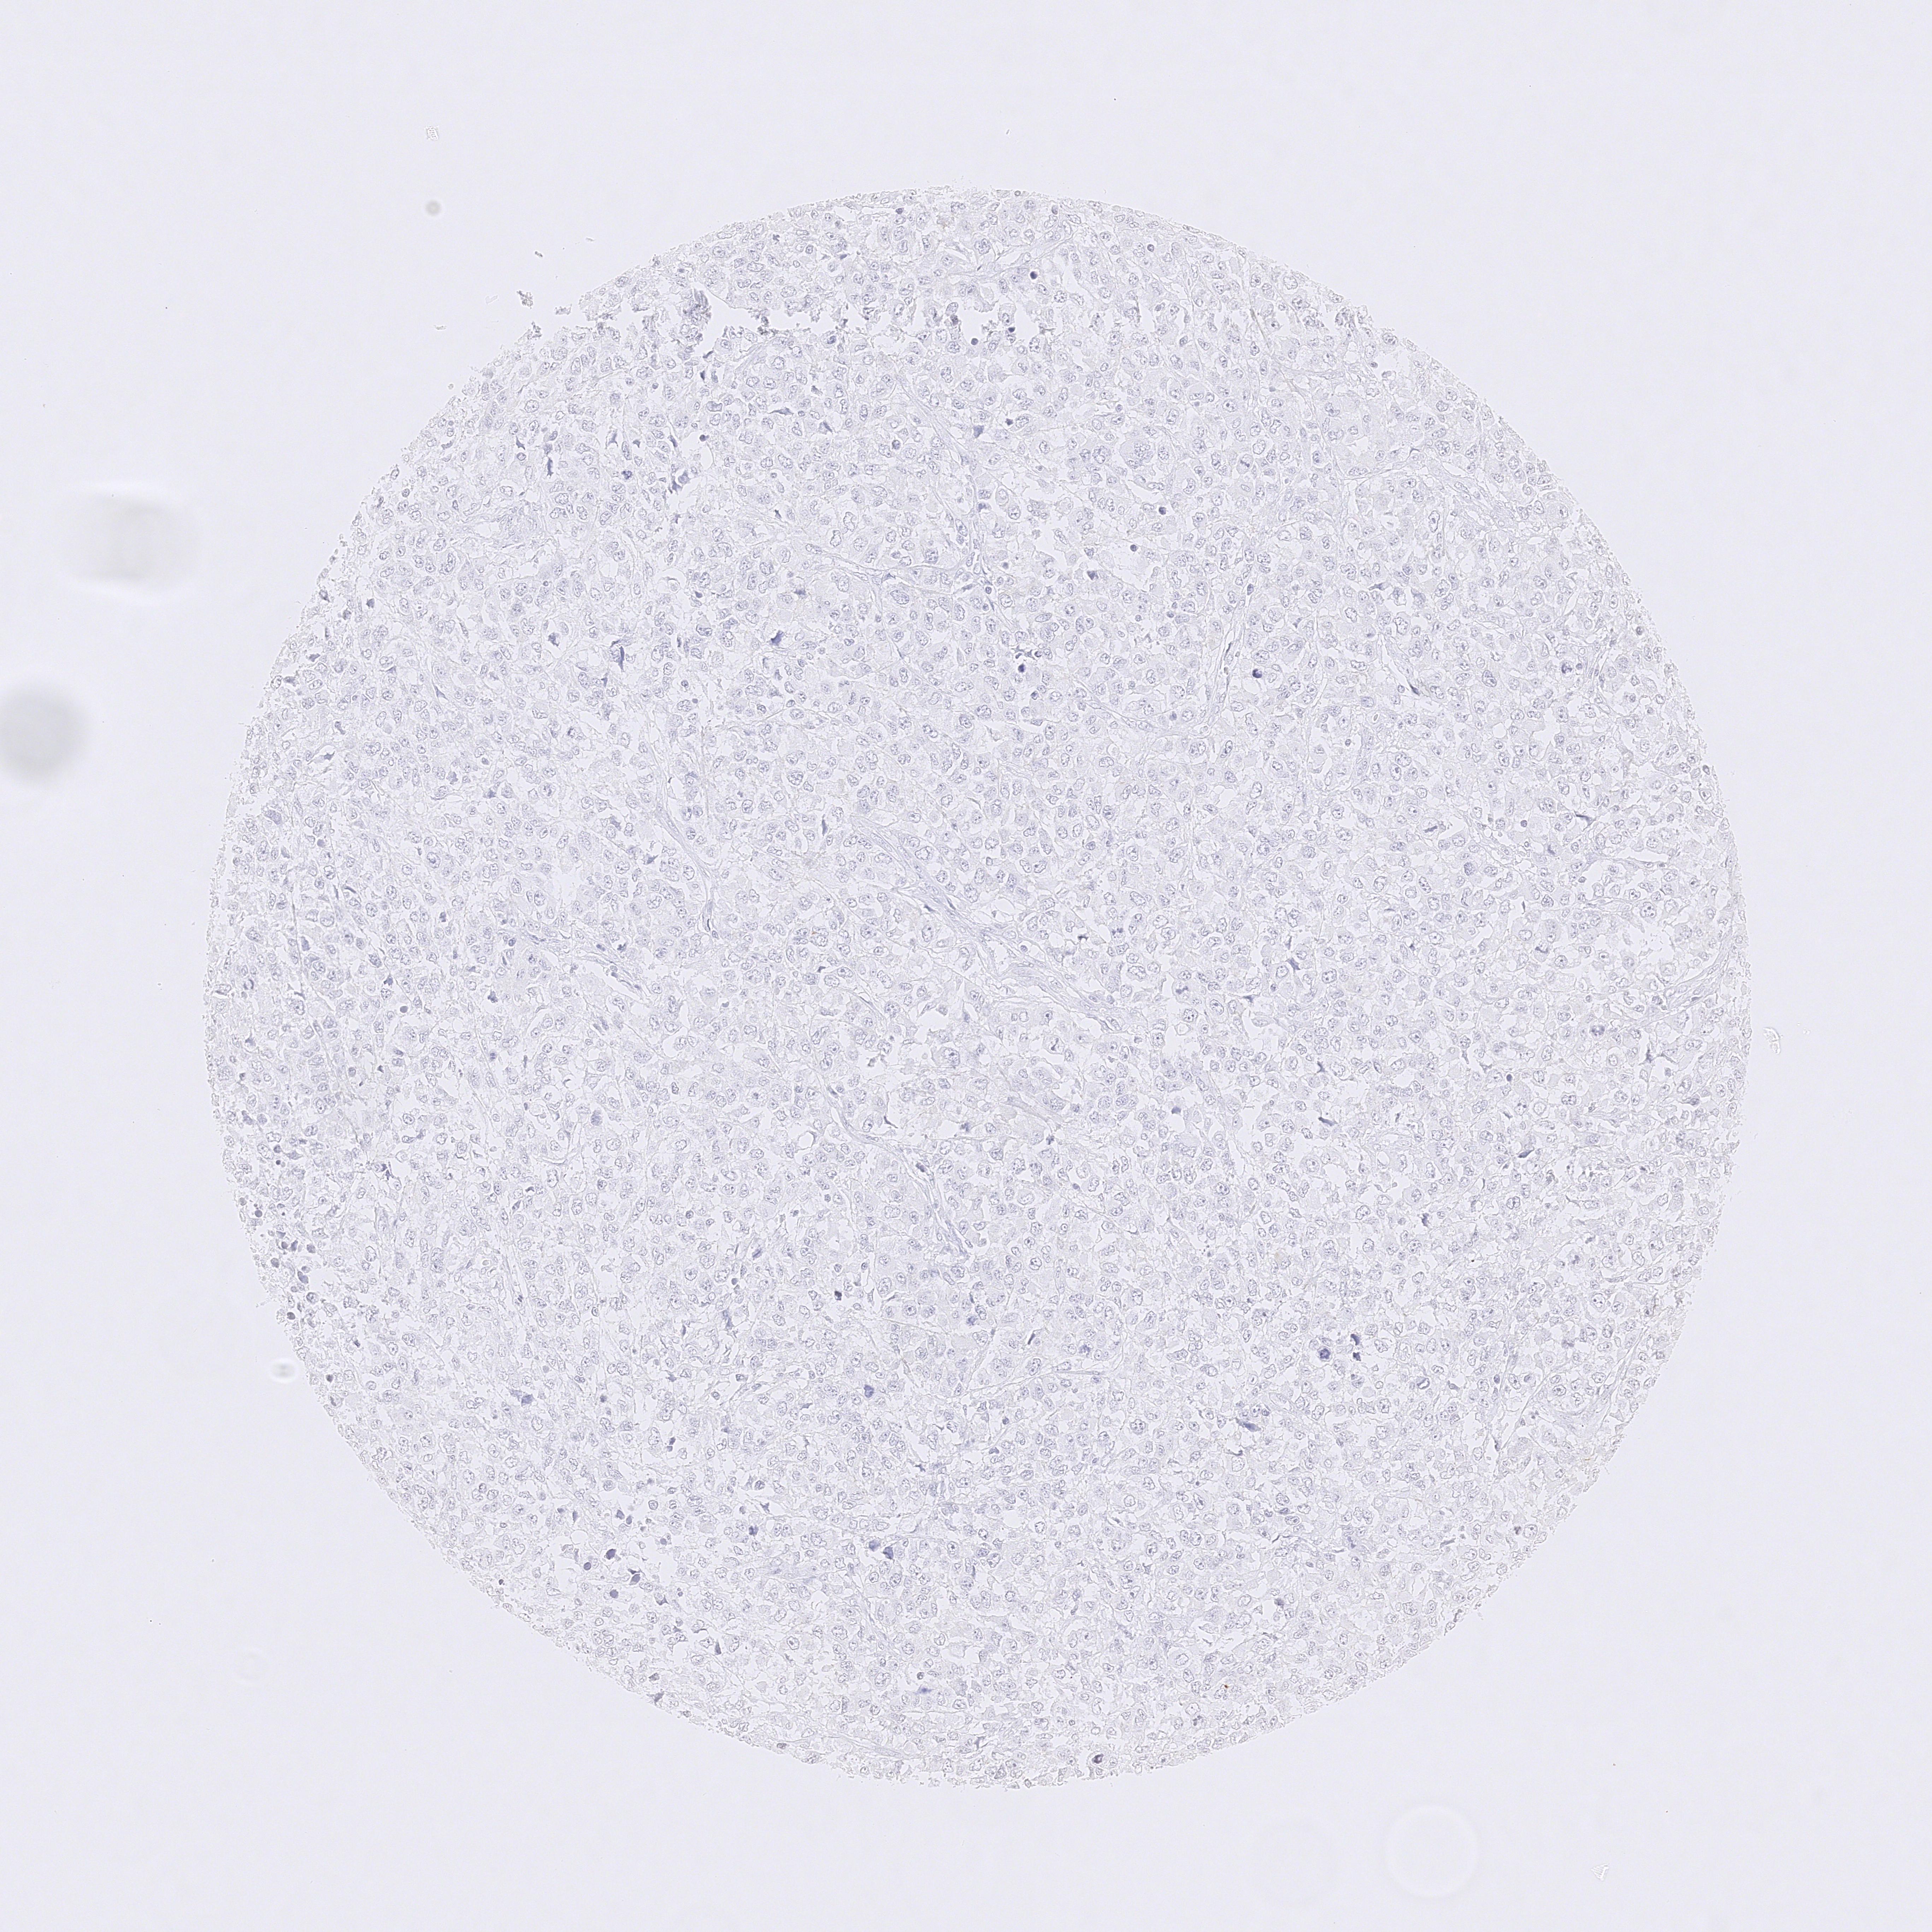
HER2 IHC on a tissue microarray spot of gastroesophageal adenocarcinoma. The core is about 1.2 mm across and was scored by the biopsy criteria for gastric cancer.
HER2 score: 0
Interpretation: negative